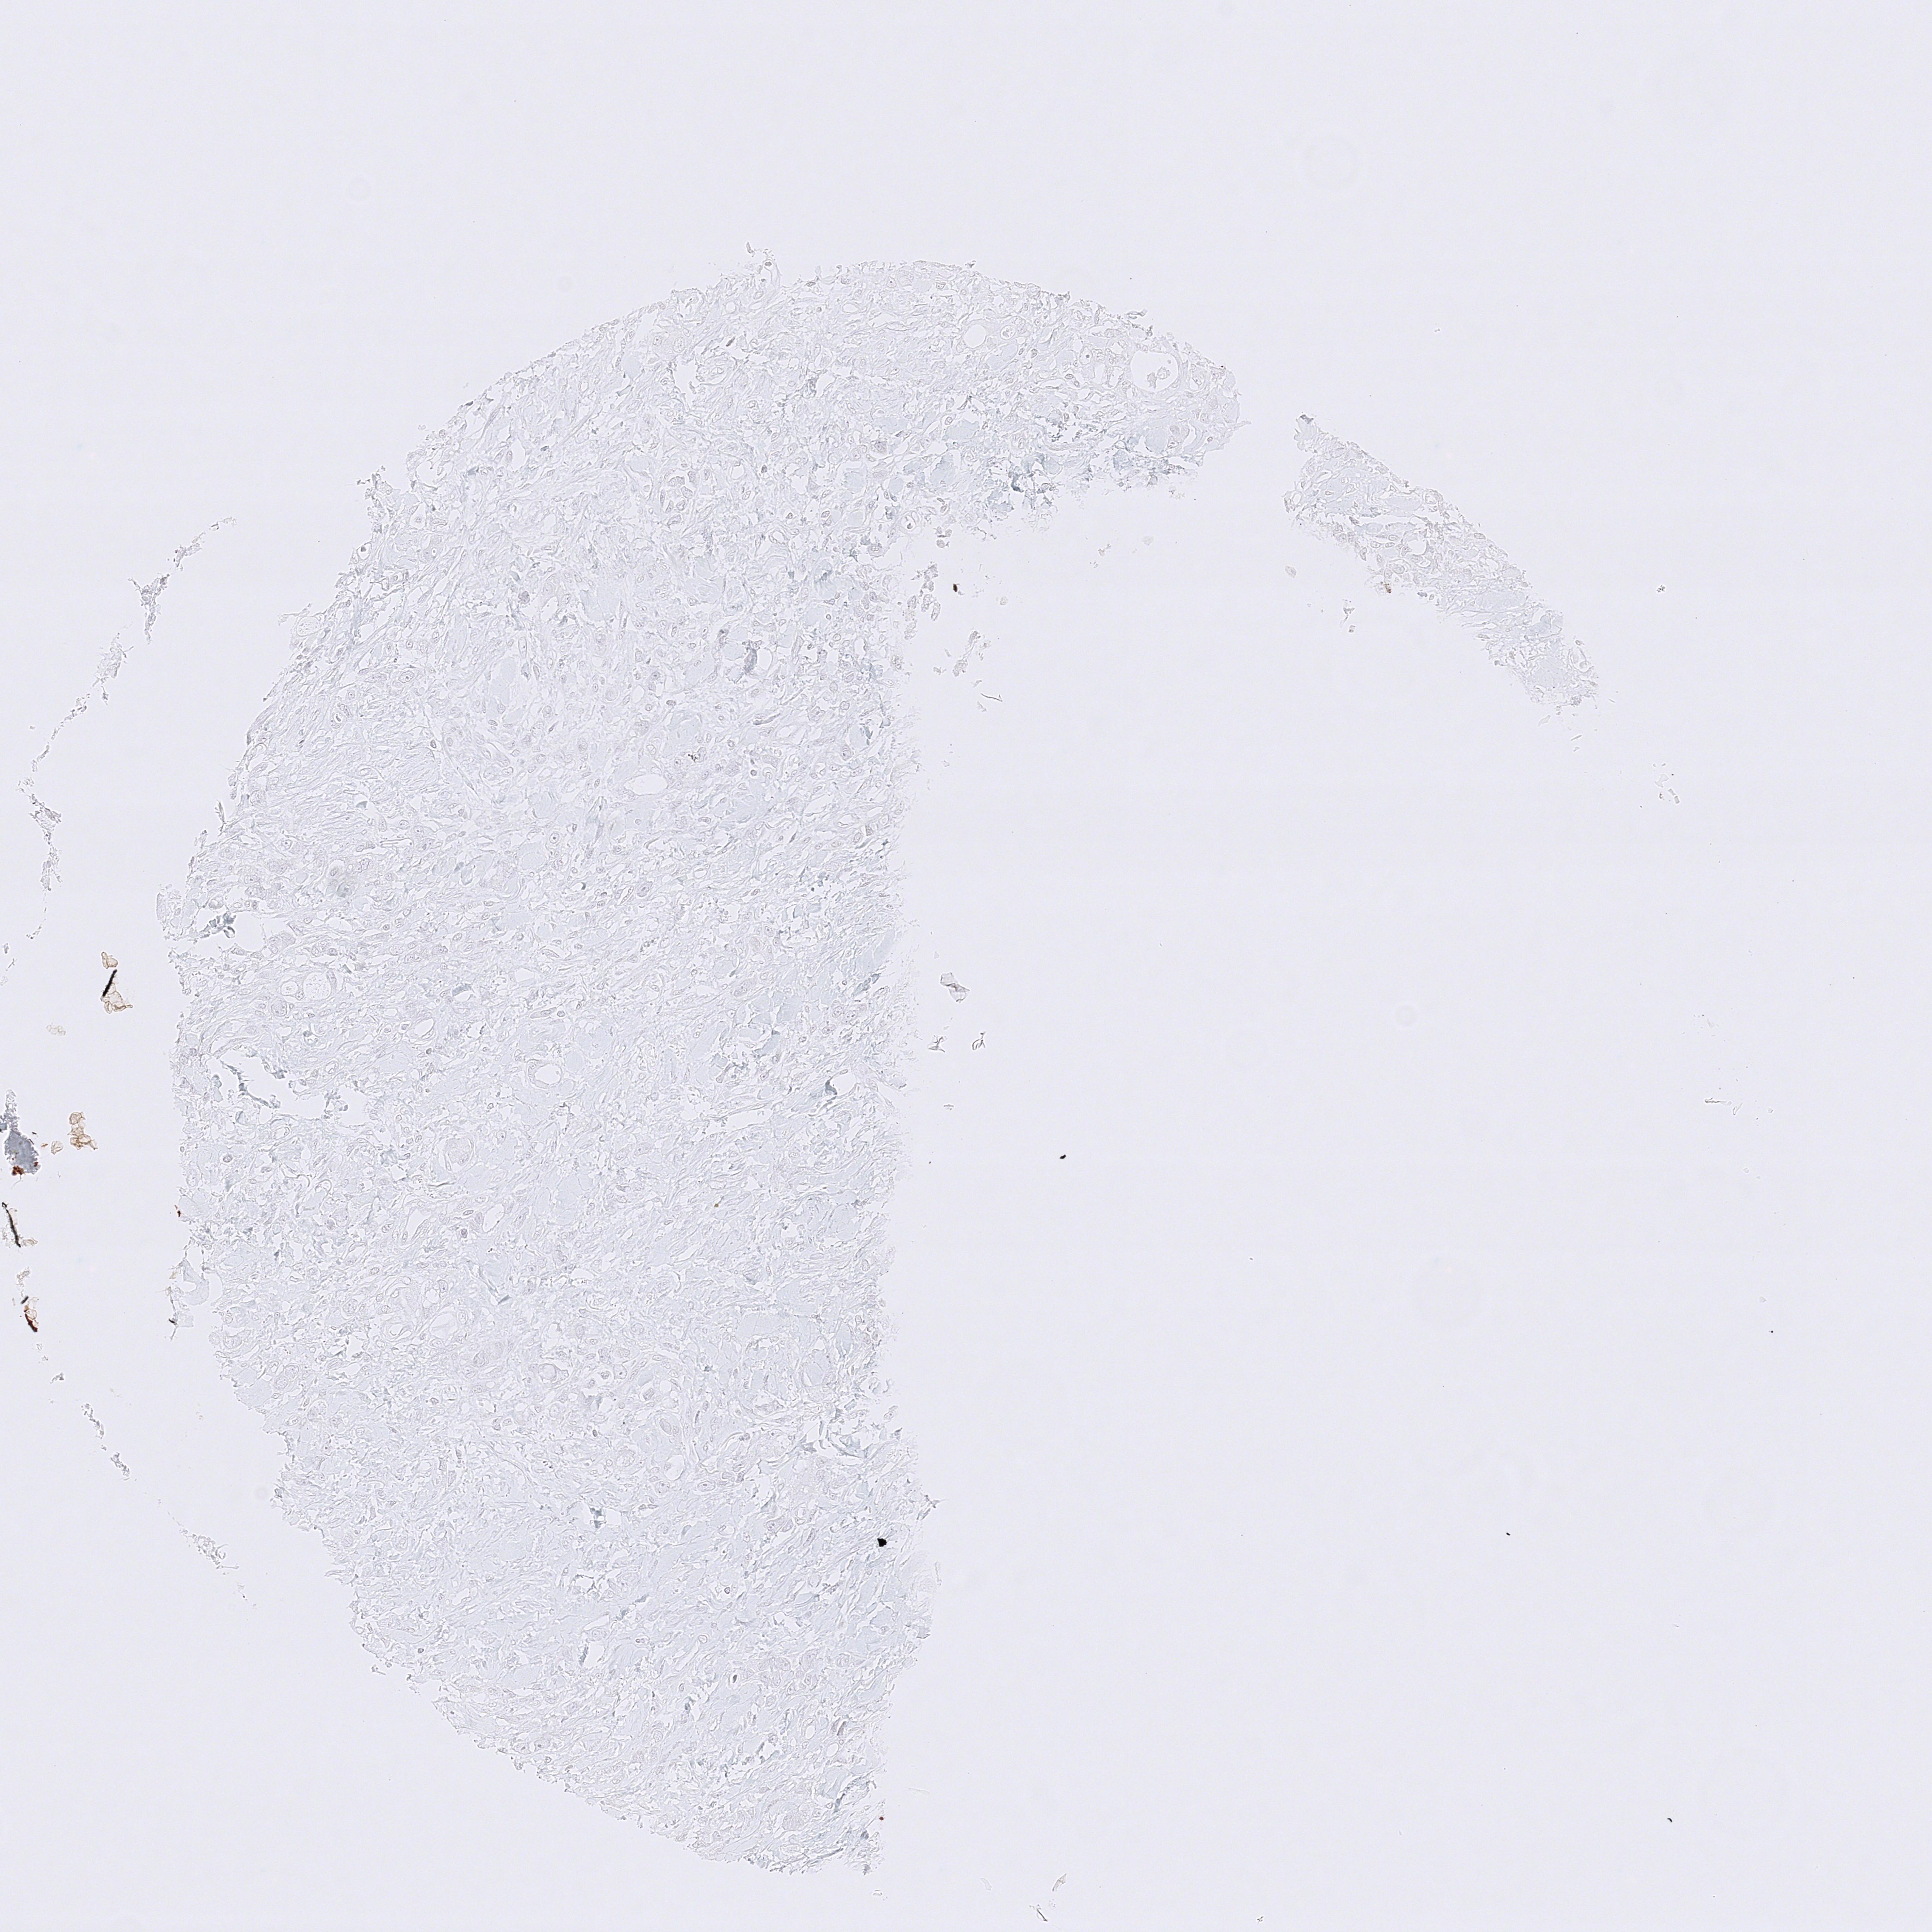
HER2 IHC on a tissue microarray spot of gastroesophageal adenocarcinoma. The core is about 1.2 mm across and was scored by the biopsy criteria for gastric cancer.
Negative for HER2 by immunohistochemistry (score 0).